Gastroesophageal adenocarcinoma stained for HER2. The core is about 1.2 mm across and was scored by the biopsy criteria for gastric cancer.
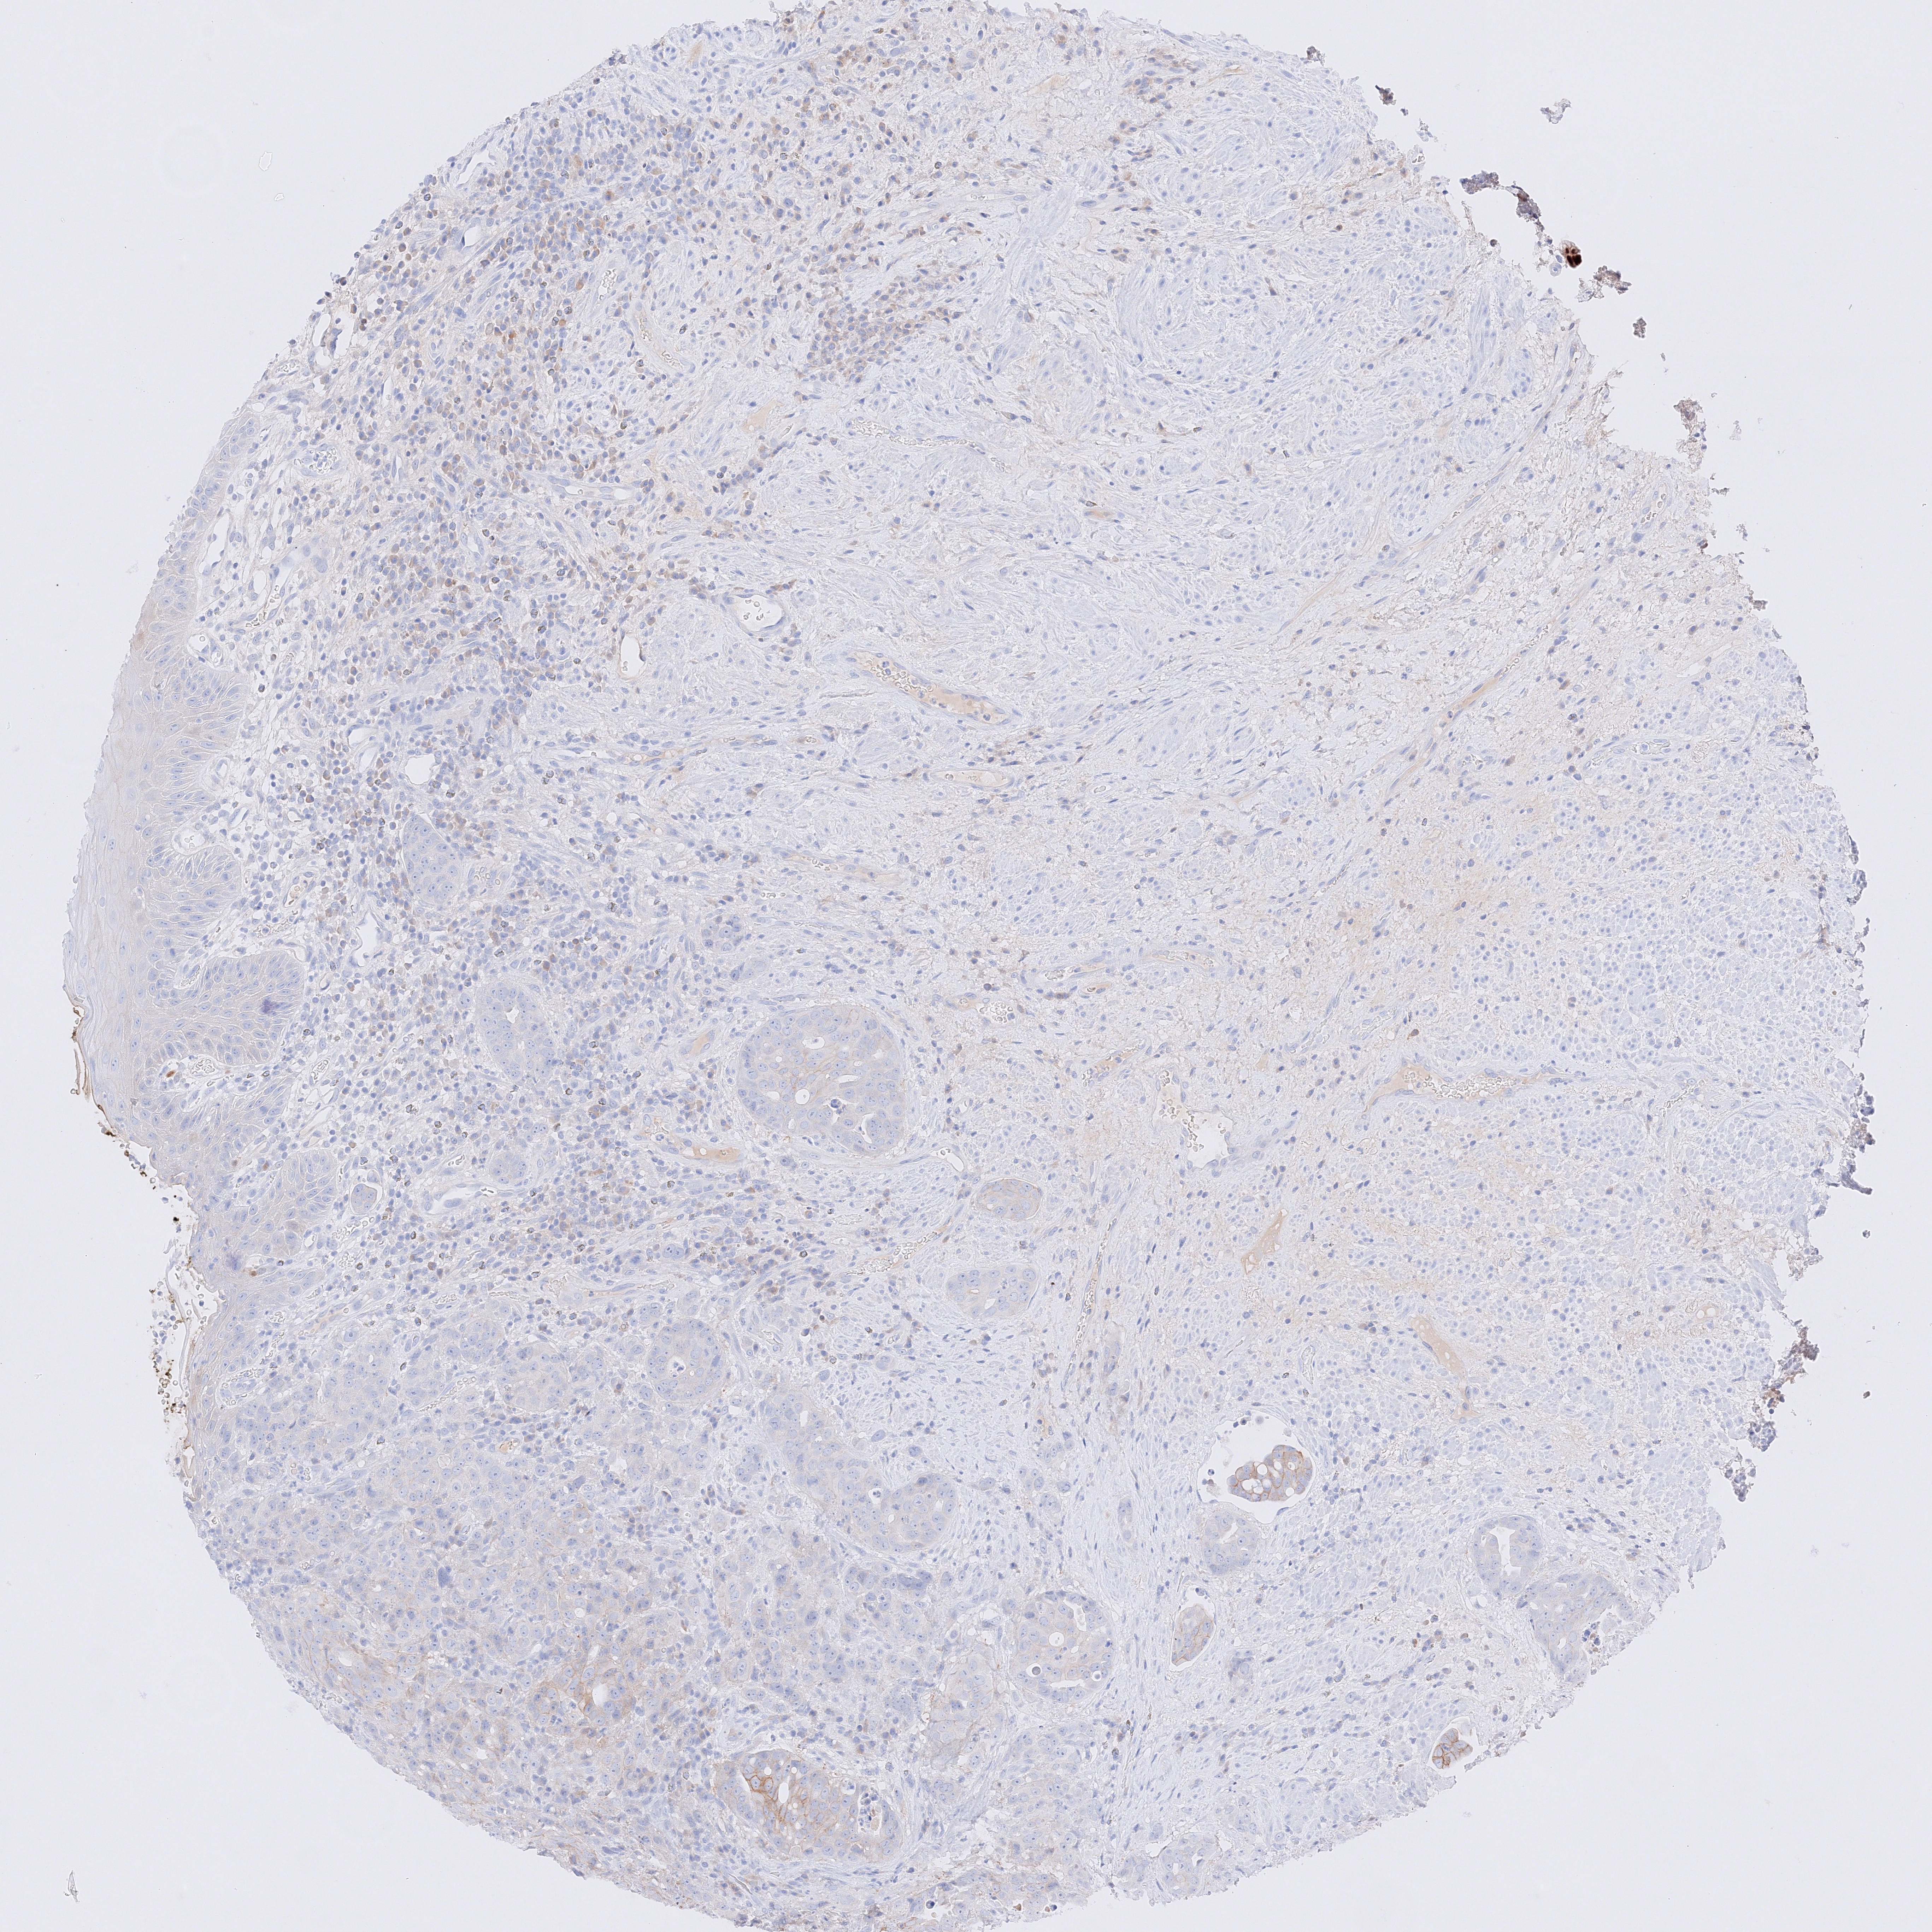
The core is HER2-negative.